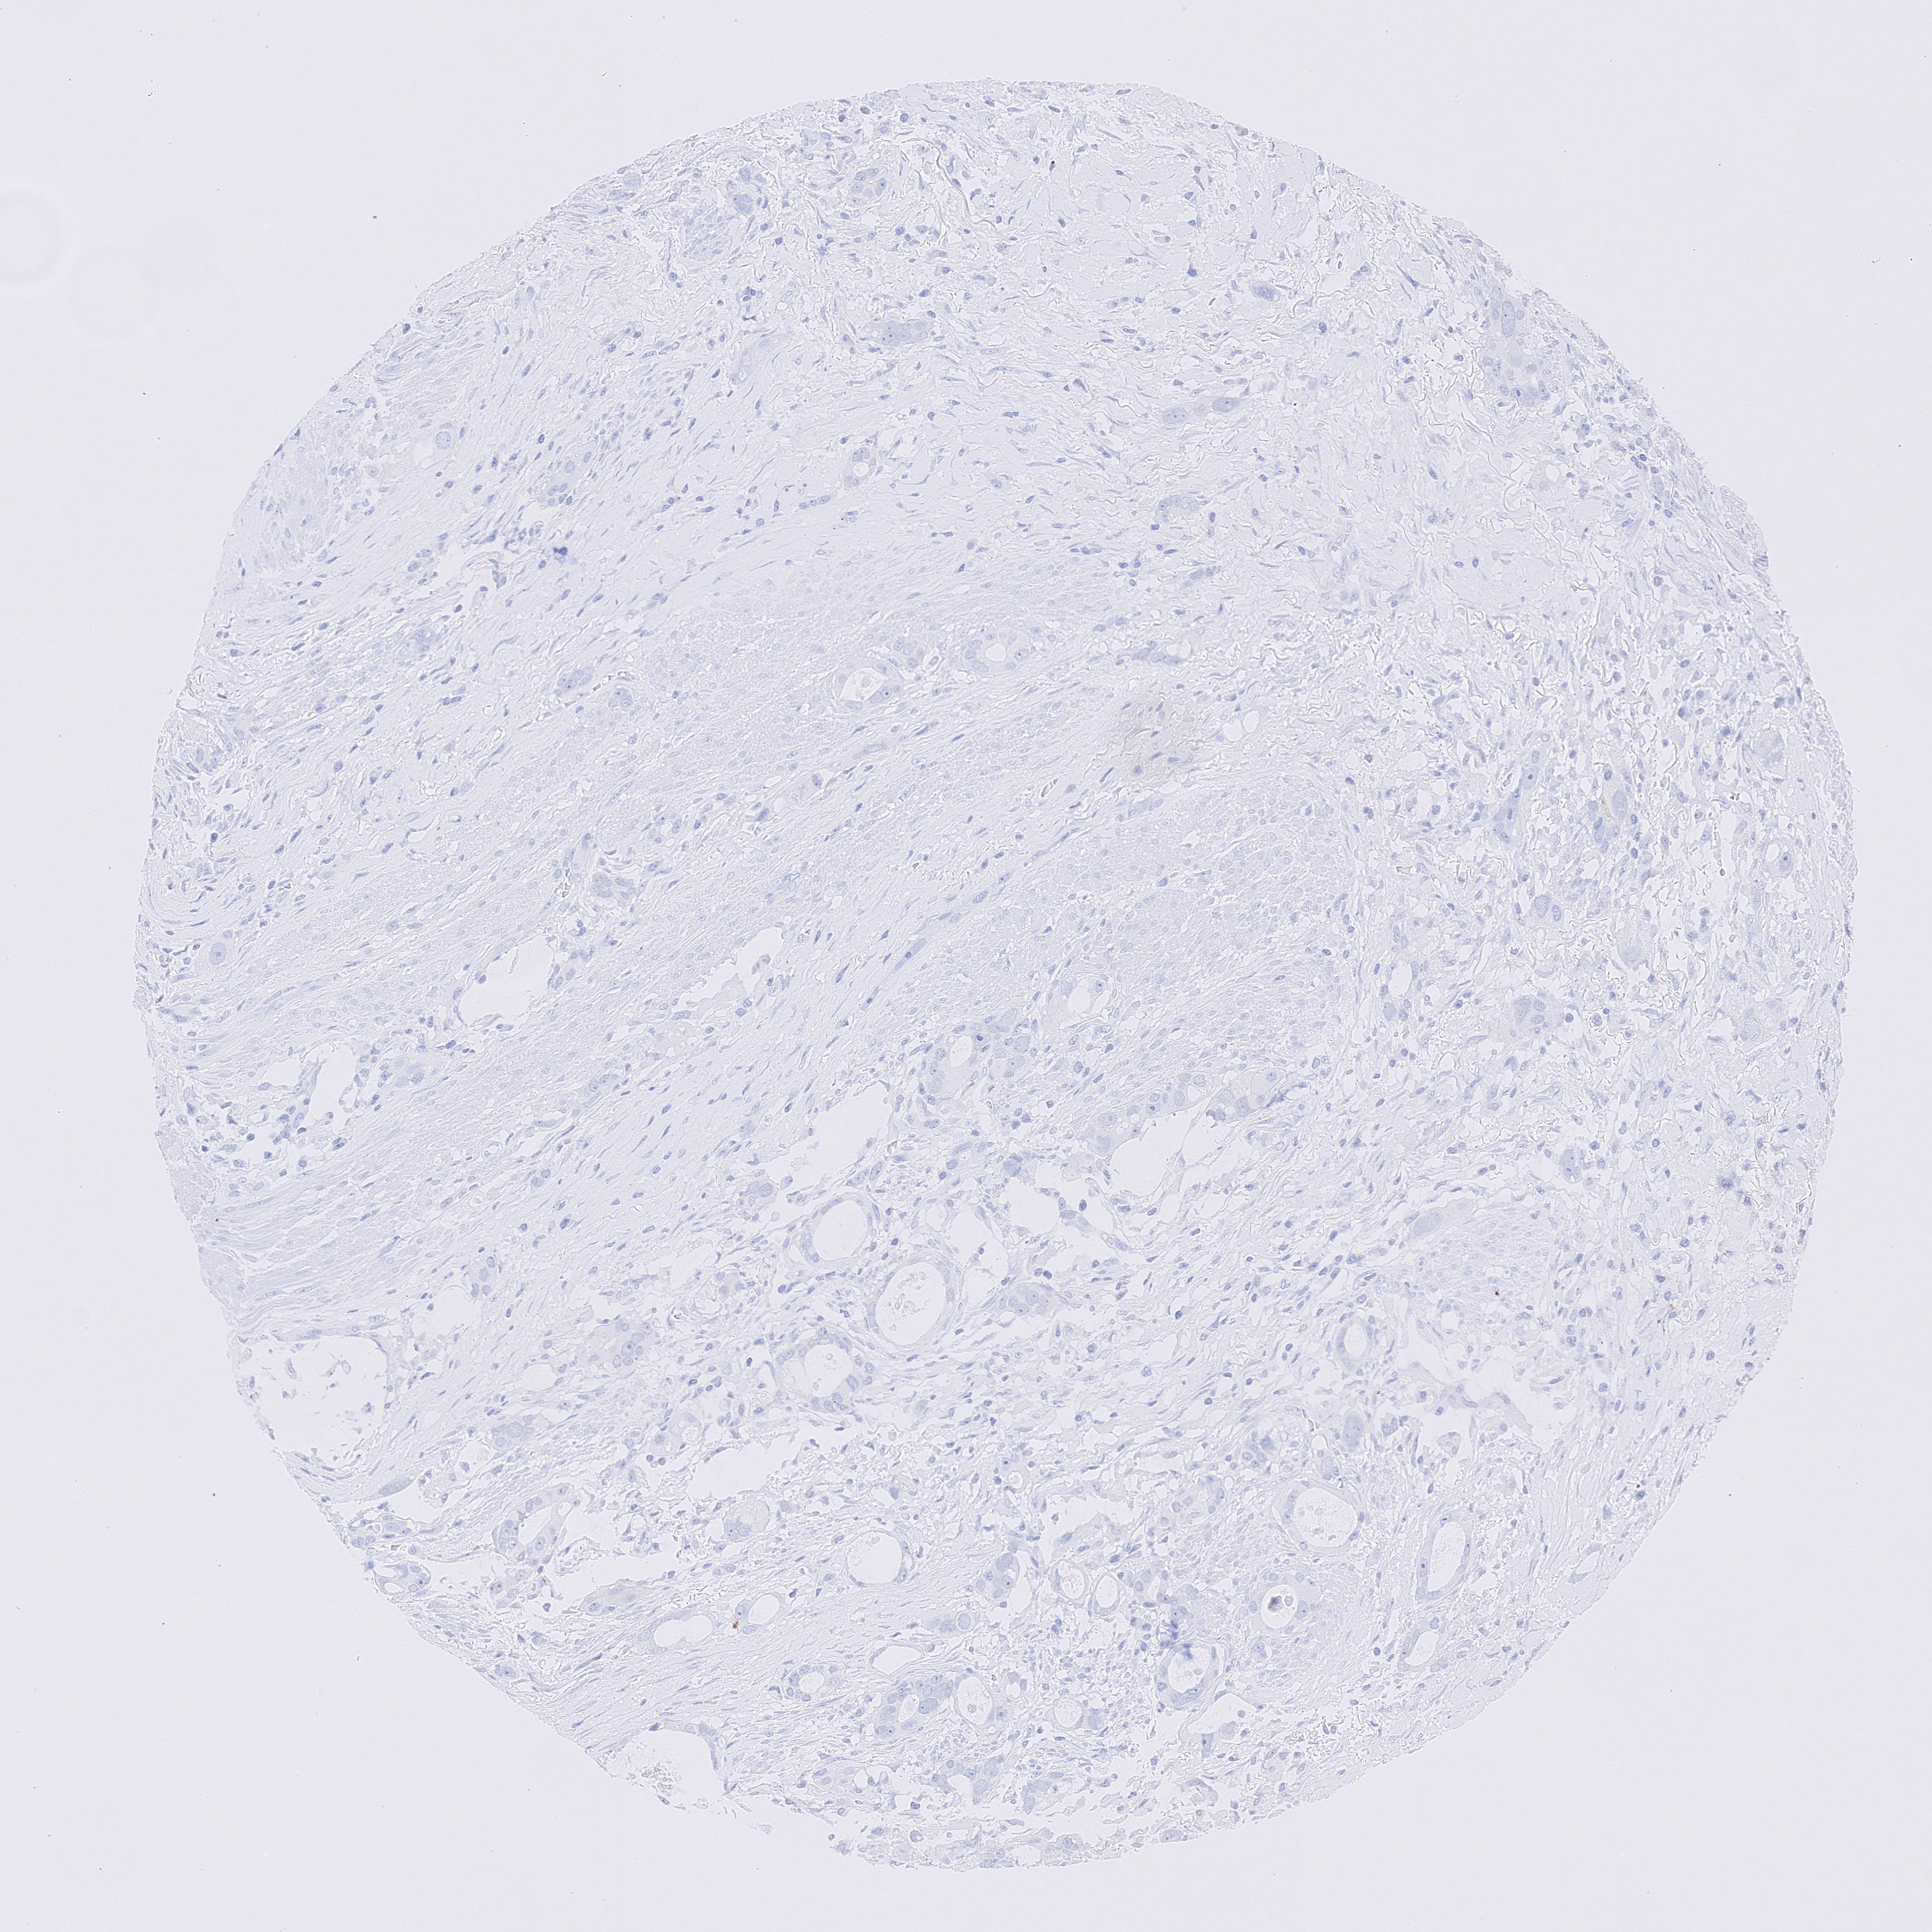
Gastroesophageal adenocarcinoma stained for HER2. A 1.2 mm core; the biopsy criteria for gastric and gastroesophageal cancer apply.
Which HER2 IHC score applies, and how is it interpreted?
HER2 IHC score: 0, negative. This score means no membrane staining, or staining in fewer than 5 tumor cells.